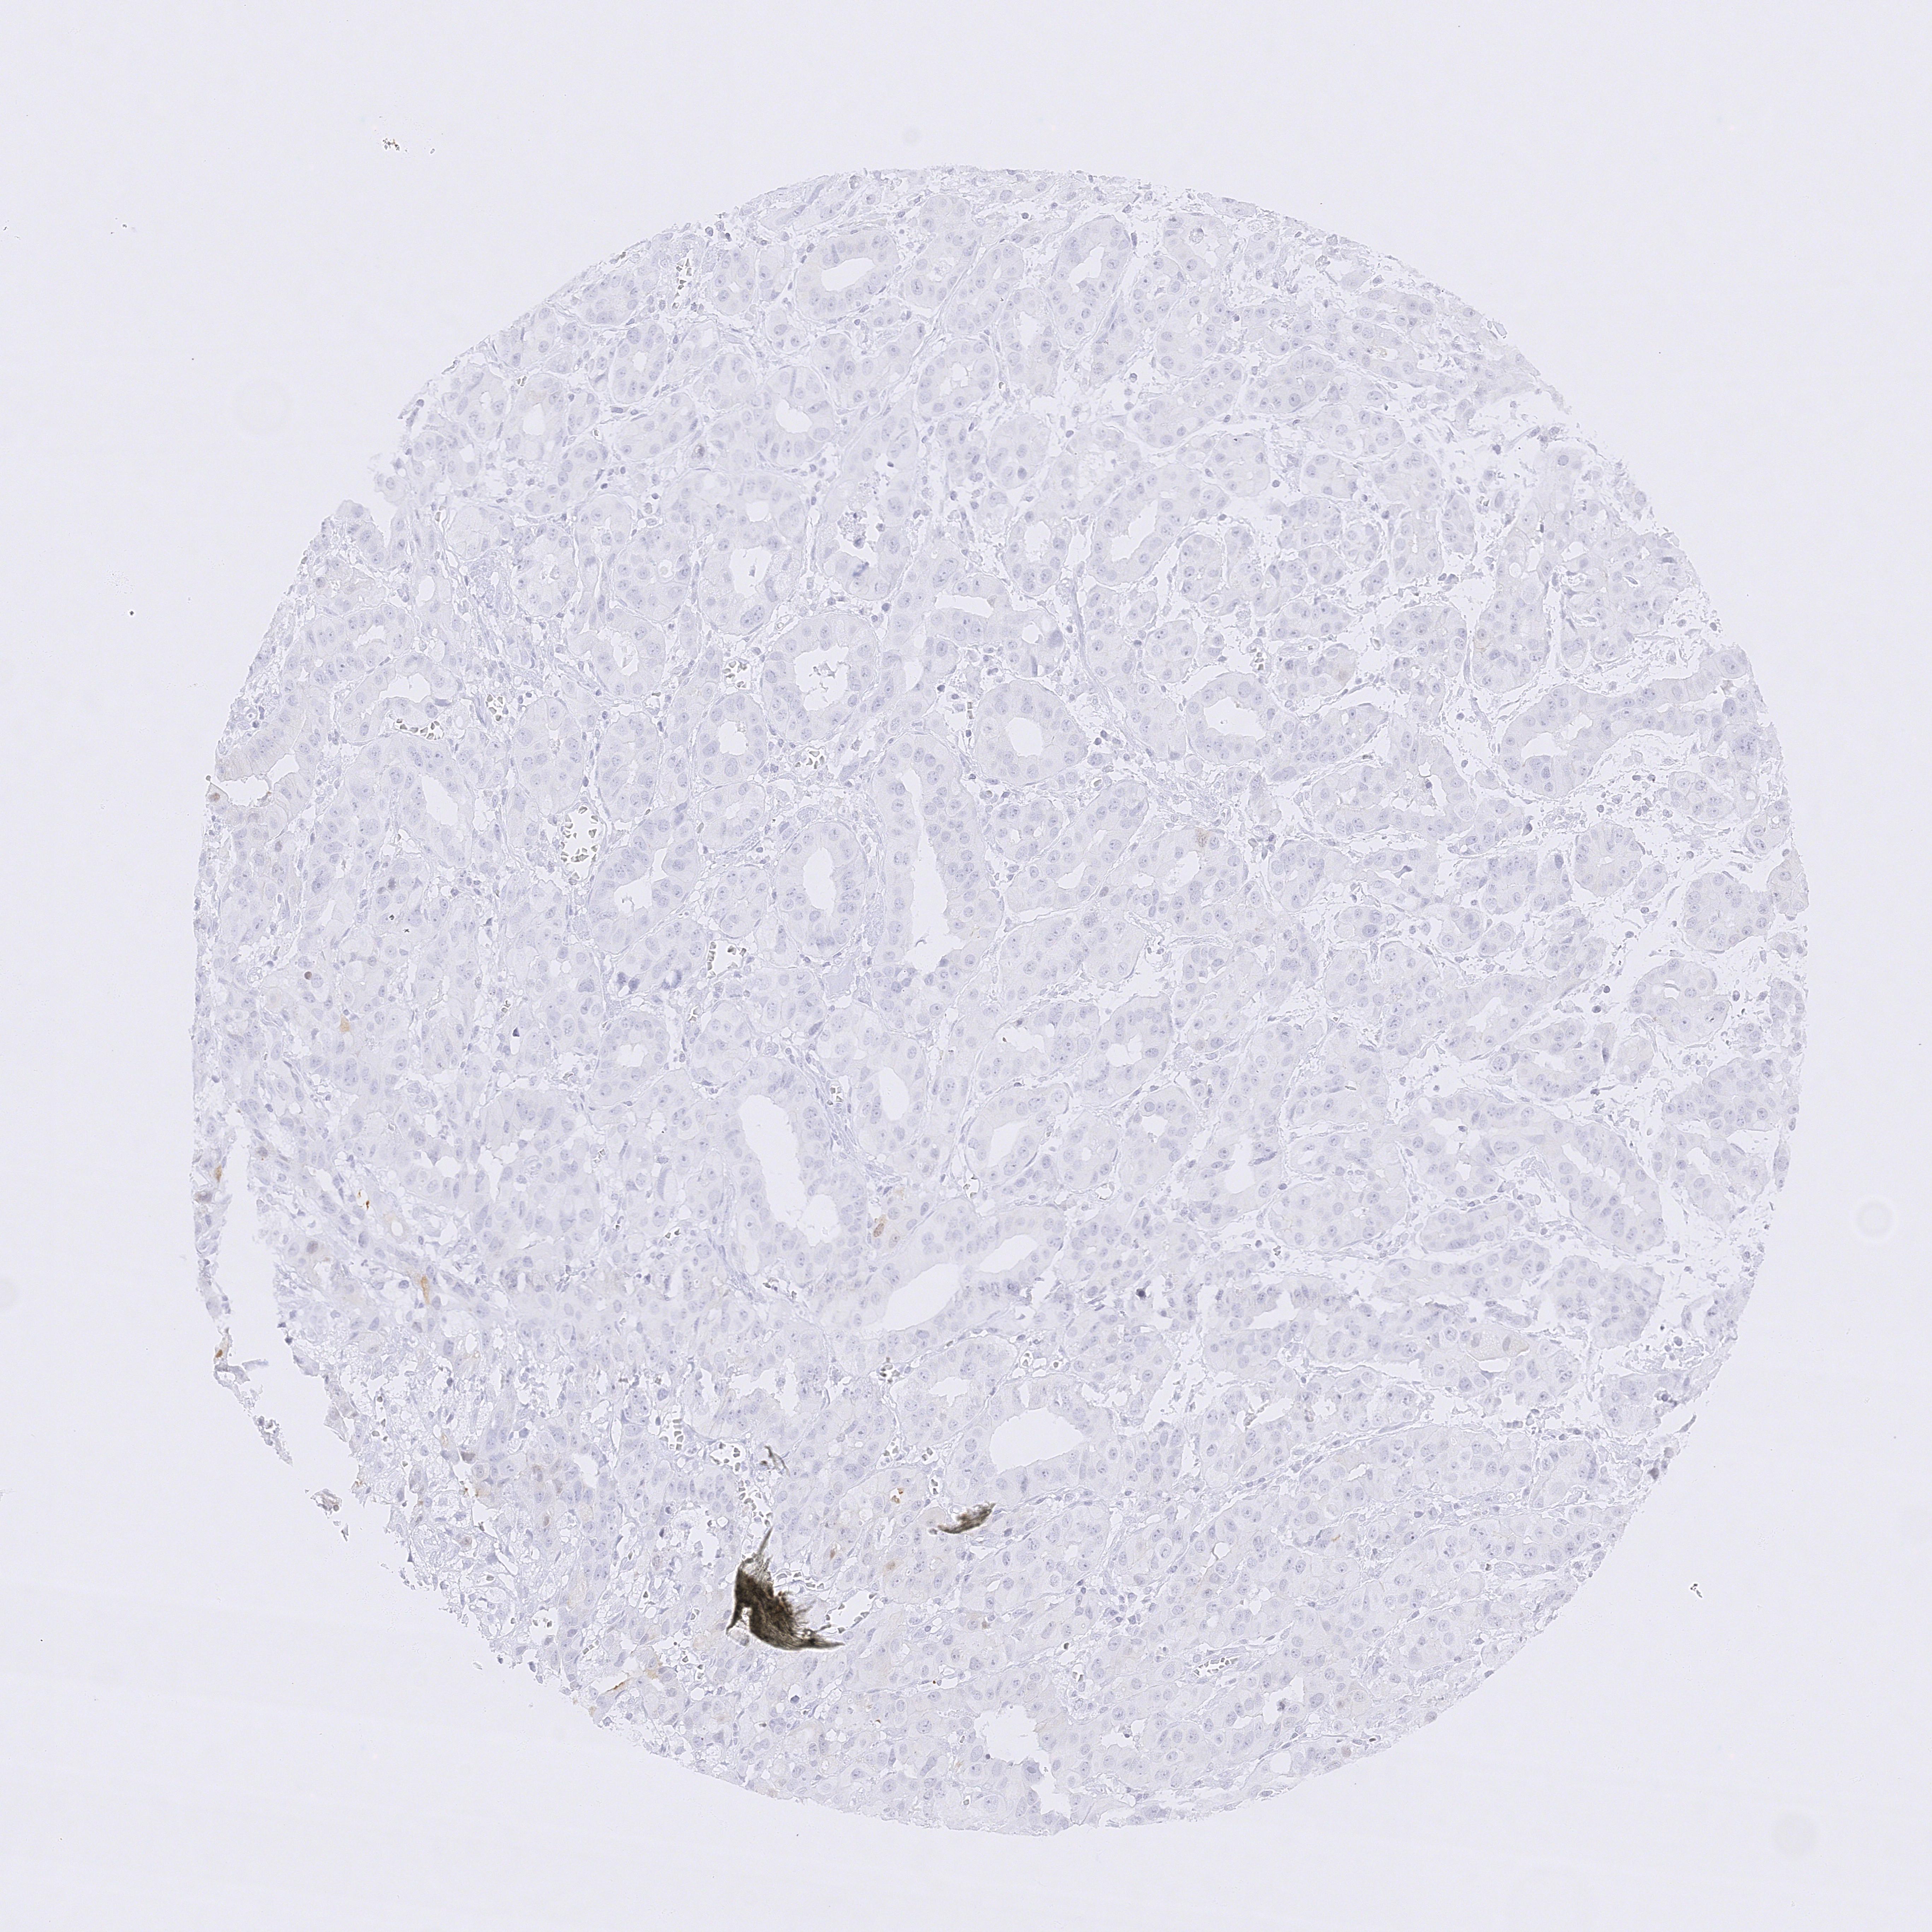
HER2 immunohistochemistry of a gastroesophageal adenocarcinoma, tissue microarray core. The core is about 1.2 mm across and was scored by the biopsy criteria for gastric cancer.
HER2 IHC score: 0
Interpretation: negative